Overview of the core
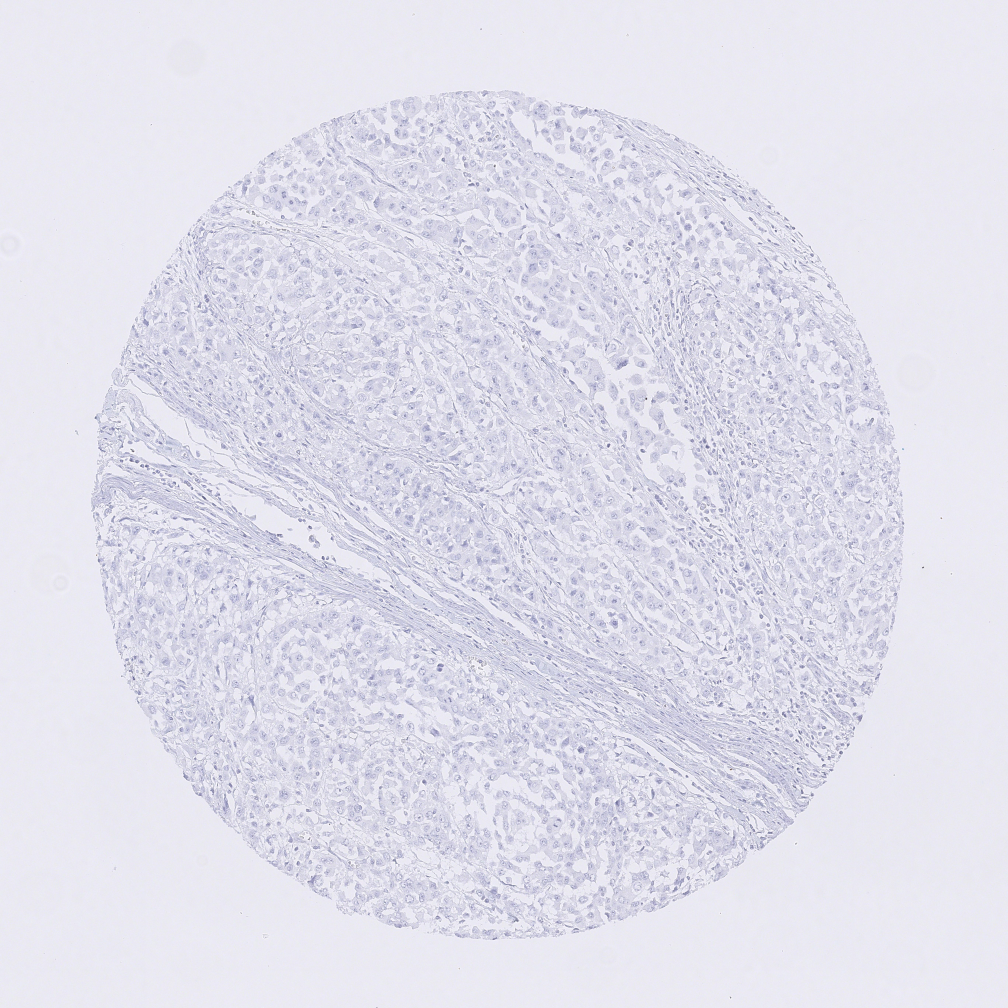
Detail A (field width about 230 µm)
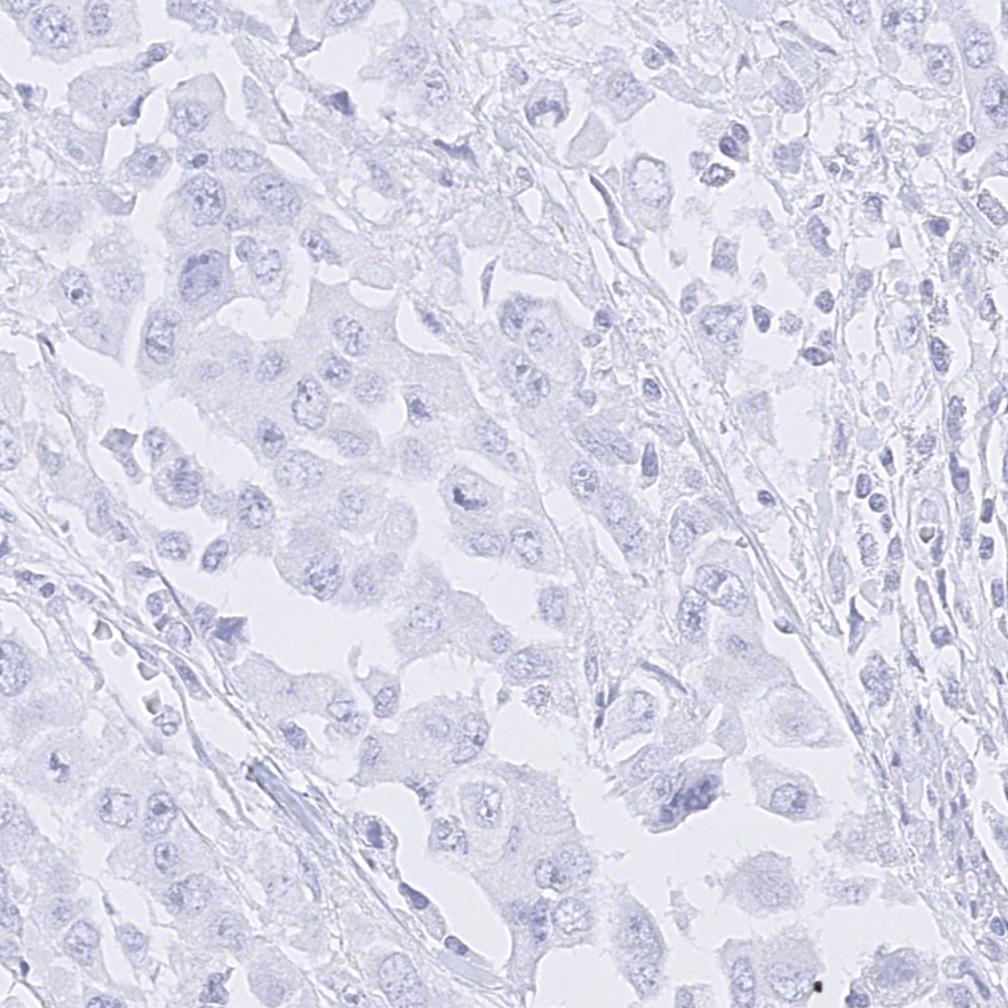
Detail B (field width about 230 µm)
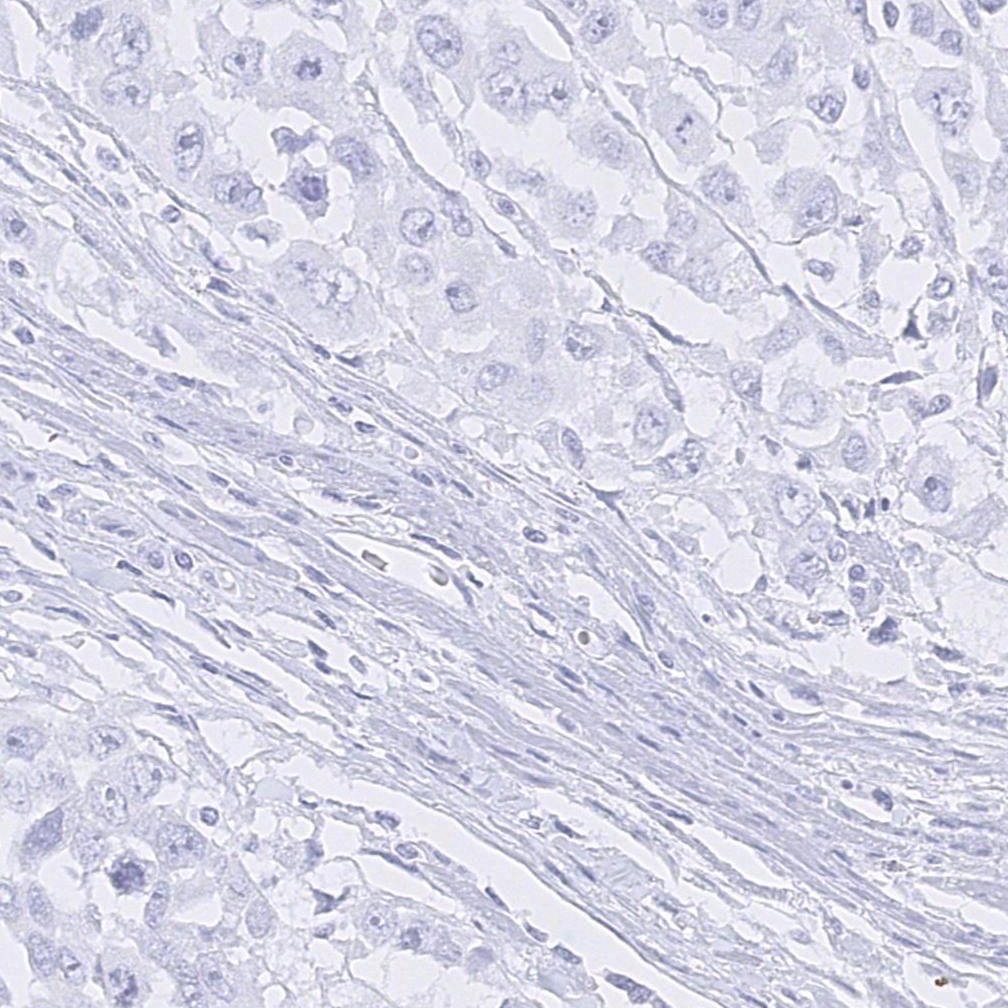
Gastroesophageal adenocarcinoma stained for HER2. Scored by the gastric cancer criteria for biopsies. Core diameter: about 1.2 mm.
HER2 IHC score: 0
Interpretation: negative